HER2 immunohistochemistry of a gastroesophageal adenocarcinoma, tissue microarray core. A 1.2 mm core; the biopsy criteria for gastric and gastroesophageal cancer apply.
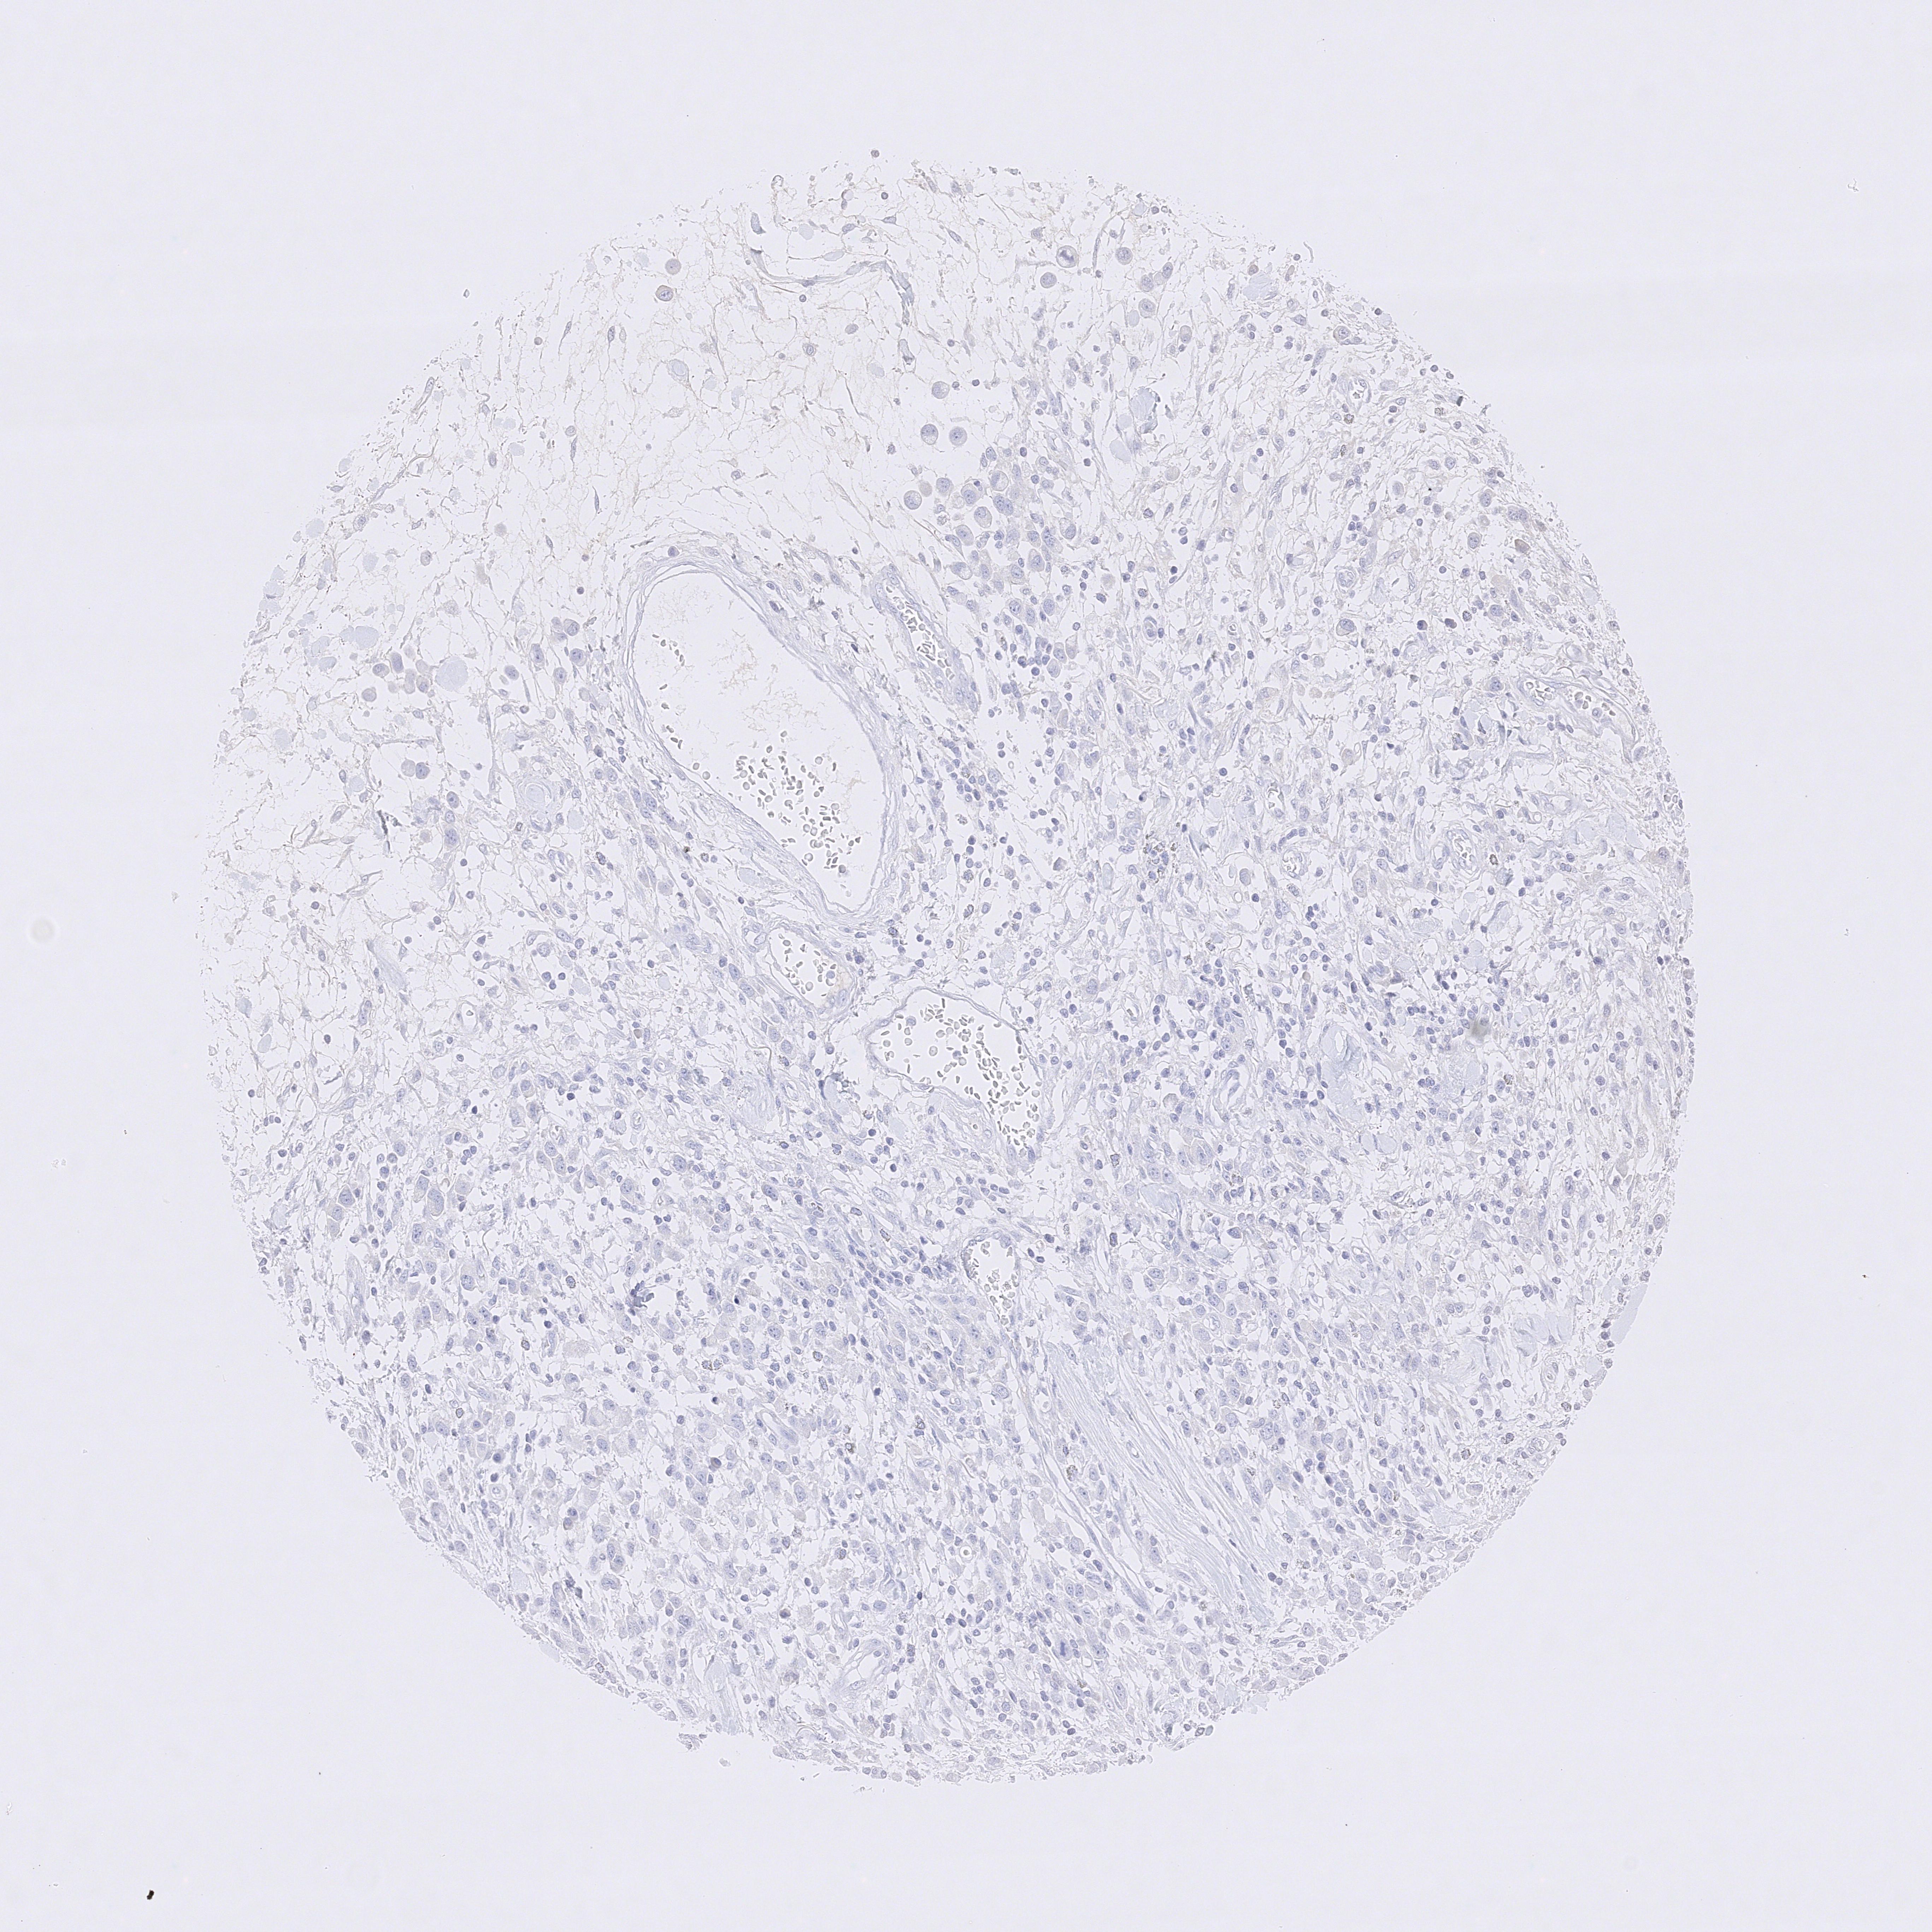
Score 0, which is negative.